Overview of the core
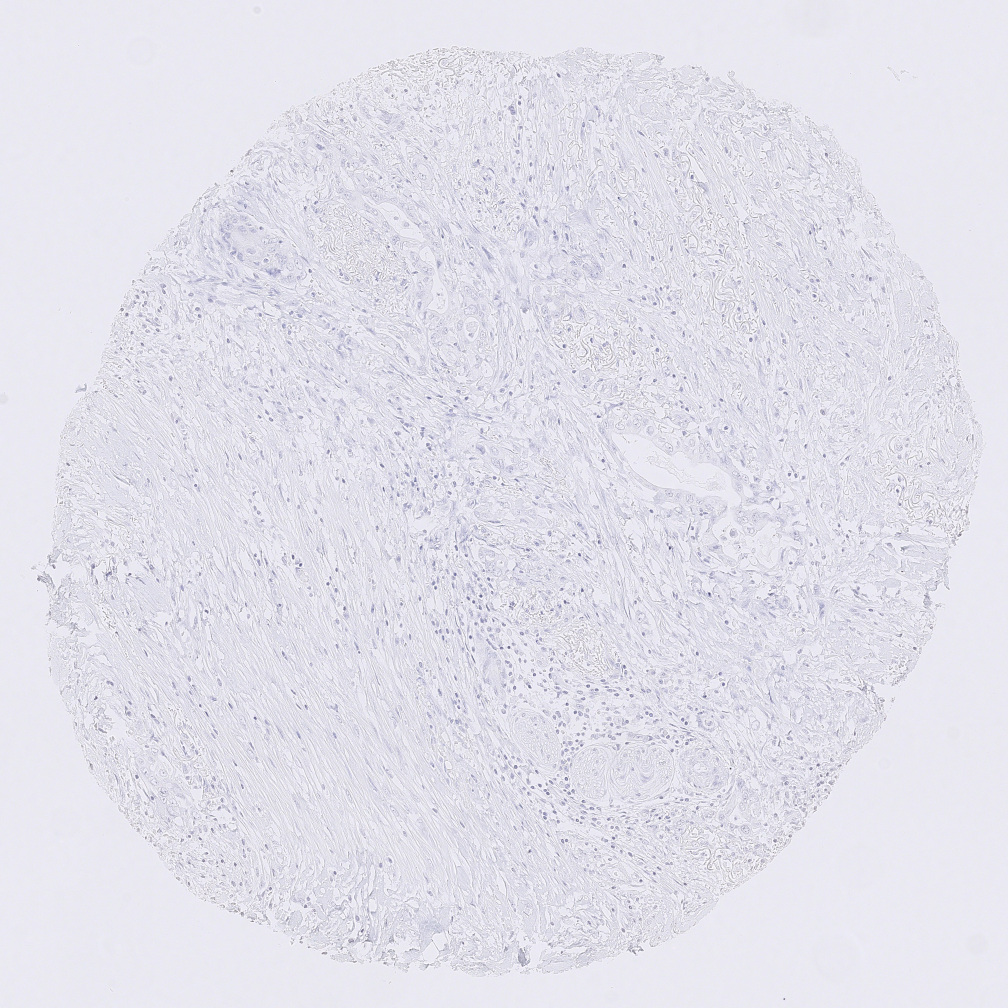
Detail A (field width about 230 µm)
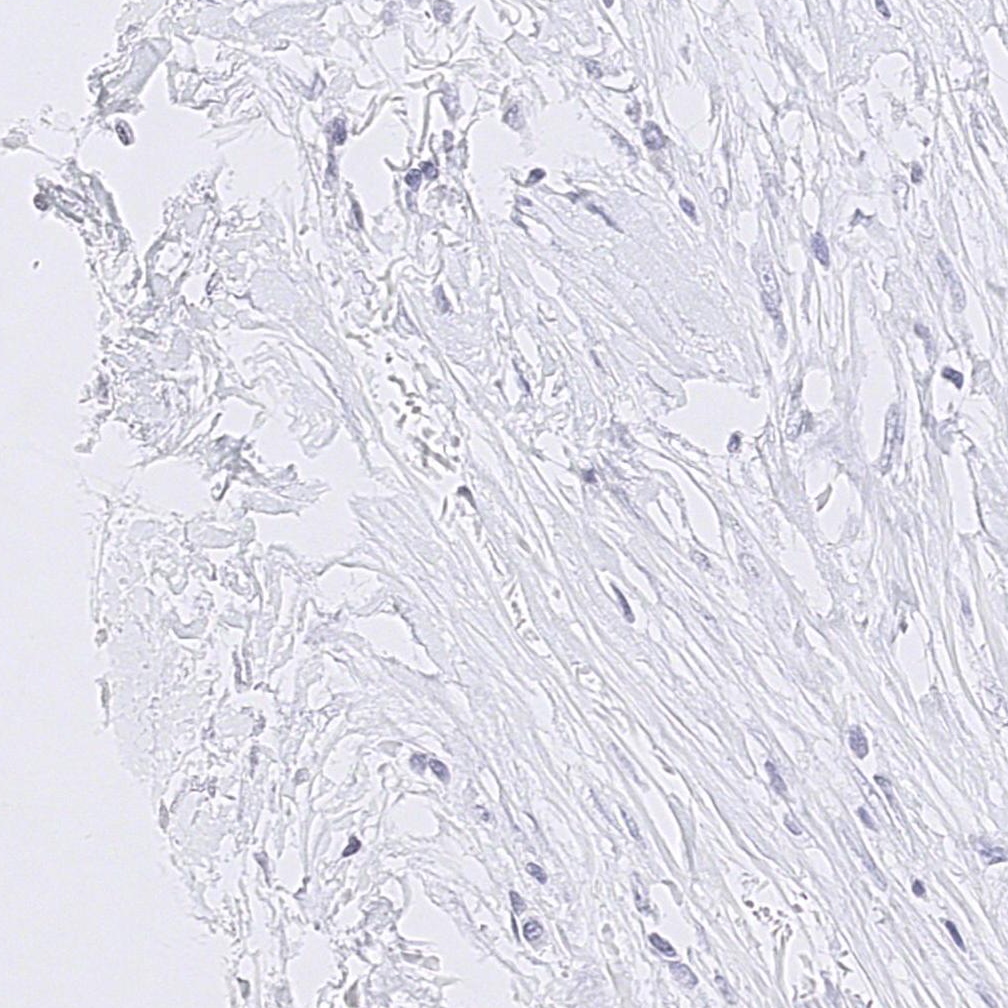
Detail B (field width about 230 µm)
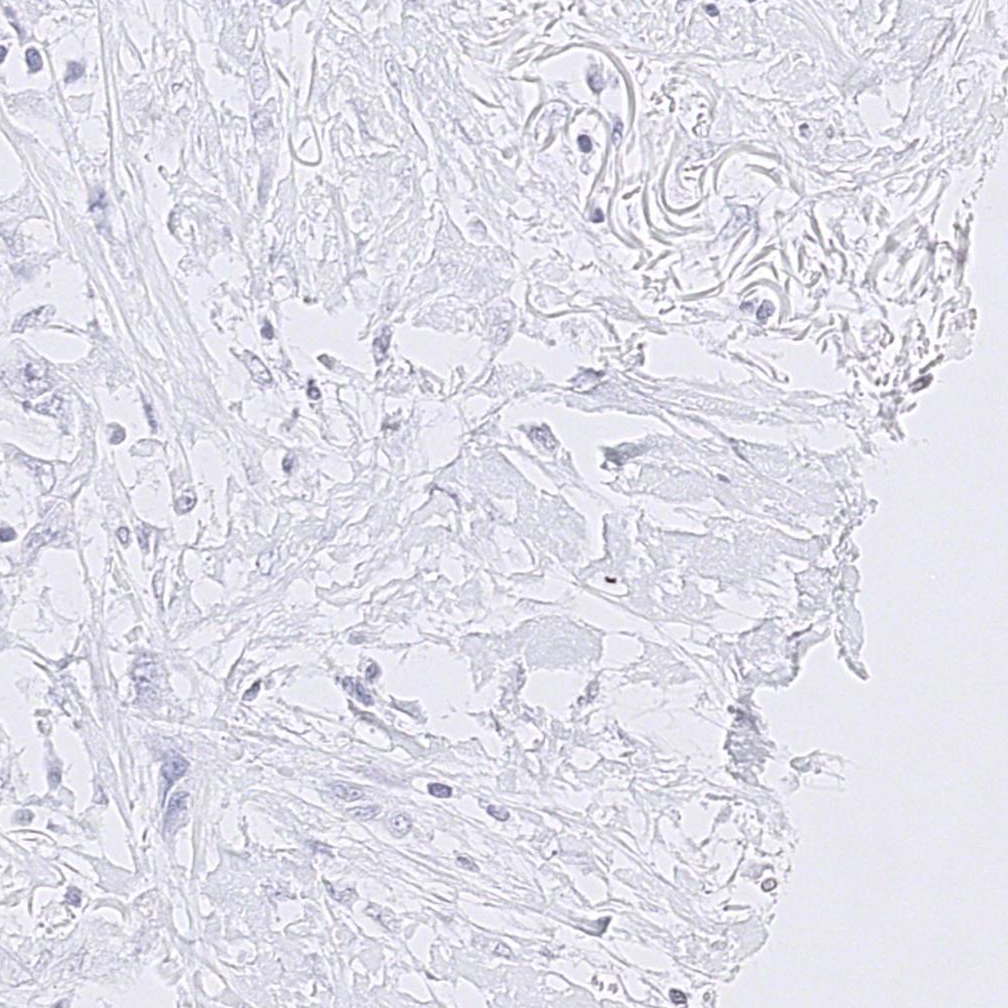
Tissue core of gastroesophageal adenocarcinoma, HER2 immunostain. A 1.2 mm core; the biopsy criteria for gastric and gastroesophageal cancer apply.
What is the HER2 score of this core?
HER2 score: 0, negative. This score means no membrane staining, or staining in fewer than 5 tumor cells.